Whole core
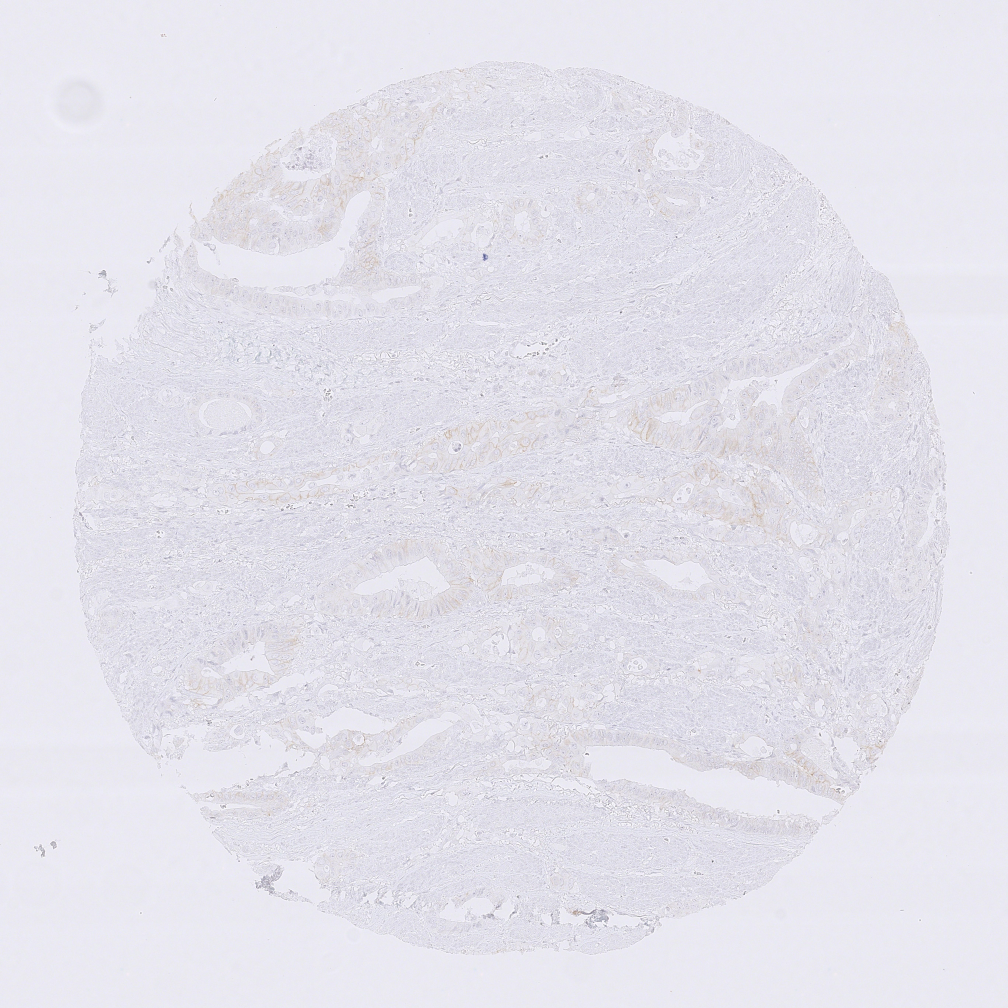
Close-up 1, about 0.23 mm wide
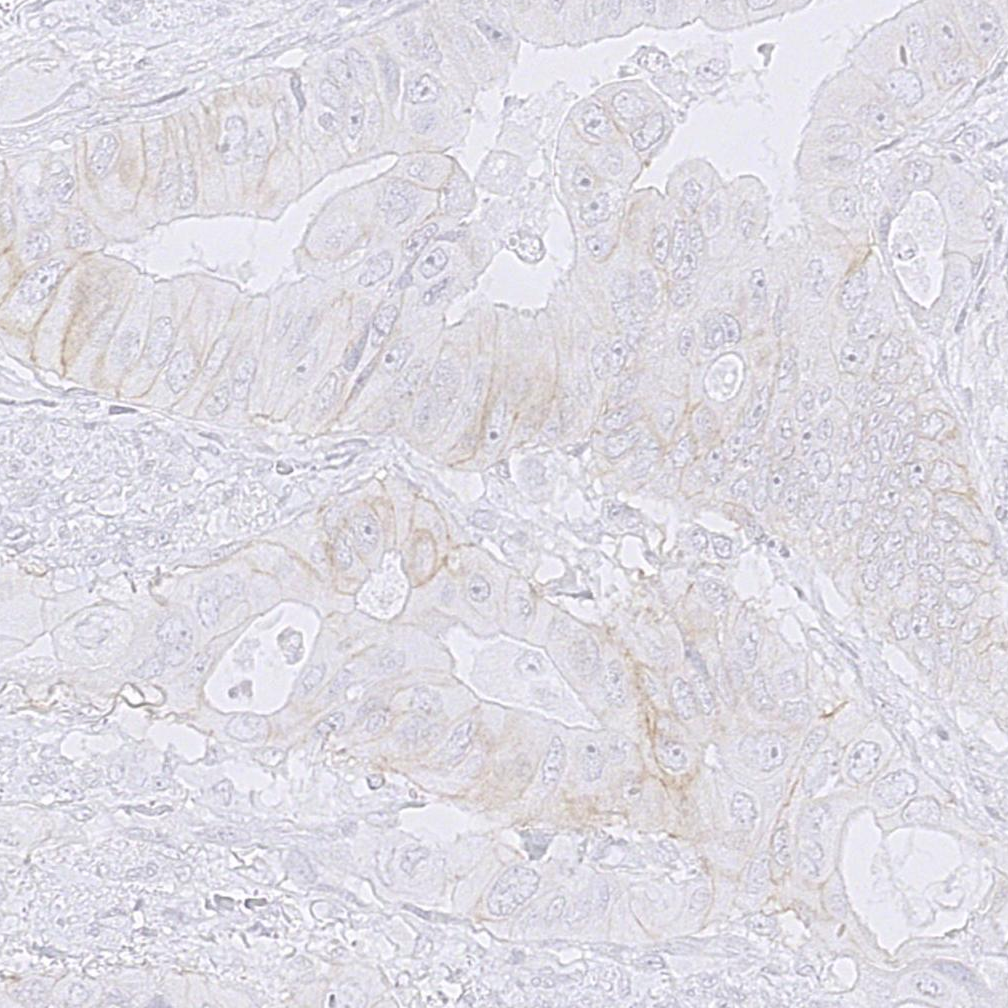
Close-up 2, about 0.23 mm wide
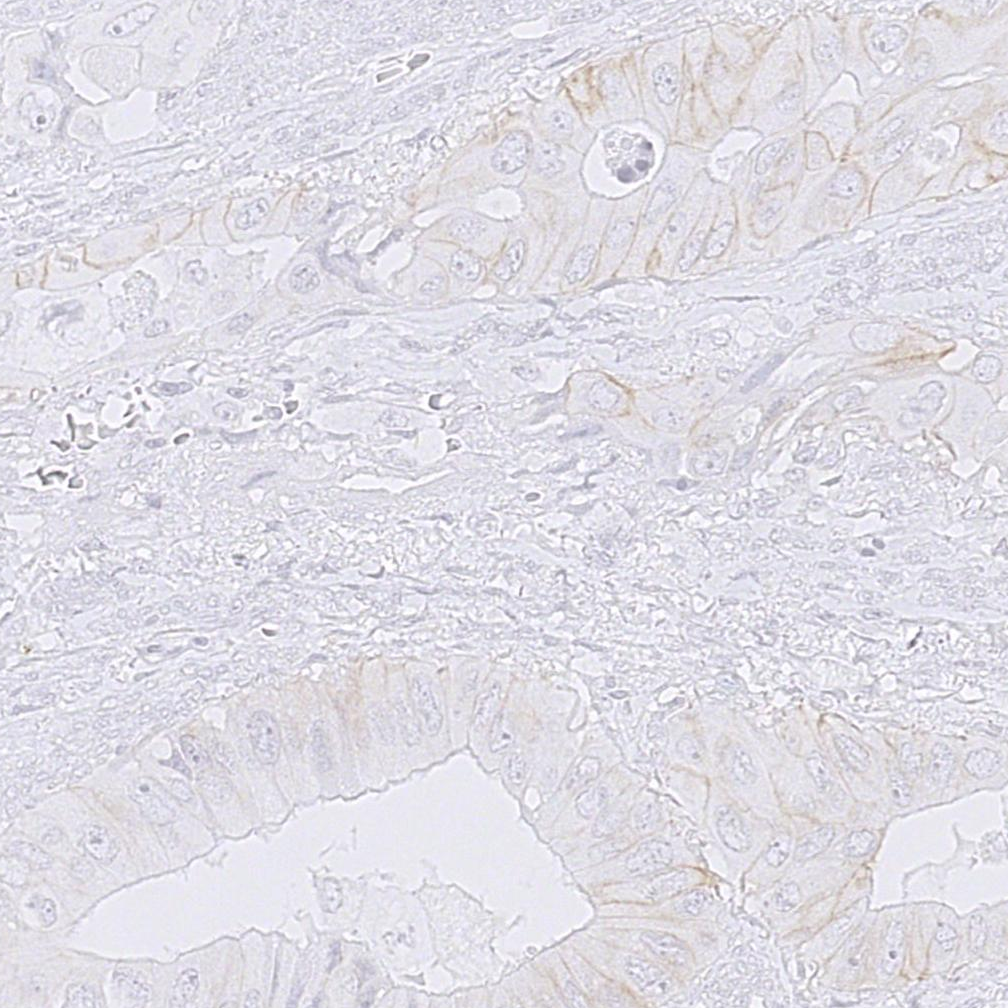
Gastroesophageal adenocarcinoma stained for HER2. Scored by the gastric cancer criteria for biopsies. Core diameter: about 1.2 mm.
HER2 IHC score: 0
Interpretation: negative